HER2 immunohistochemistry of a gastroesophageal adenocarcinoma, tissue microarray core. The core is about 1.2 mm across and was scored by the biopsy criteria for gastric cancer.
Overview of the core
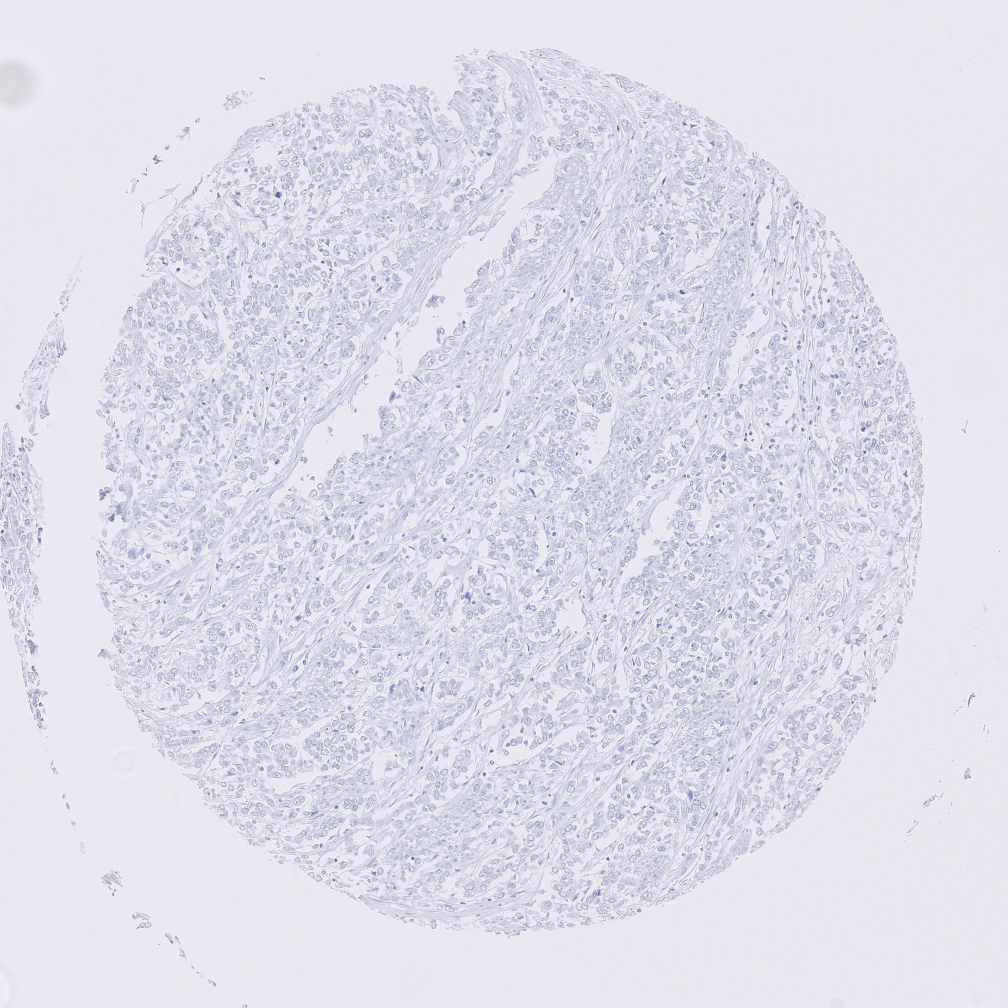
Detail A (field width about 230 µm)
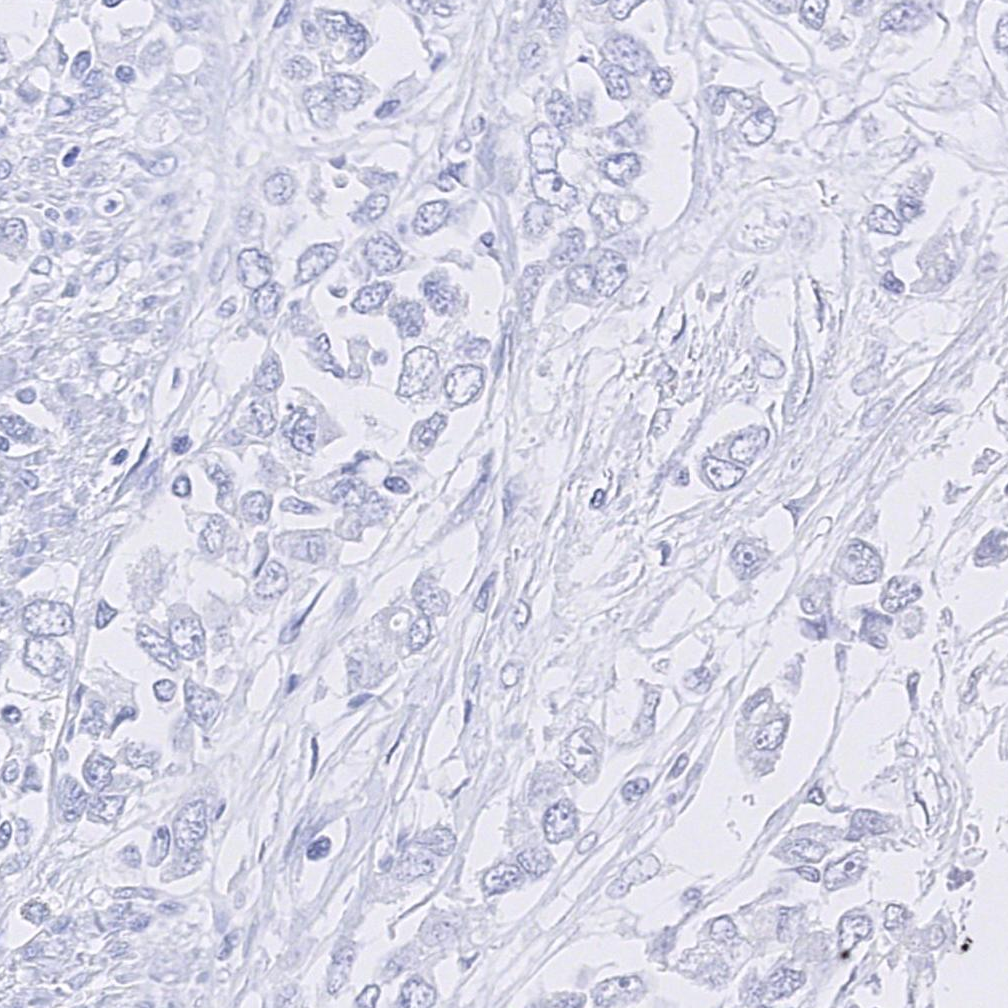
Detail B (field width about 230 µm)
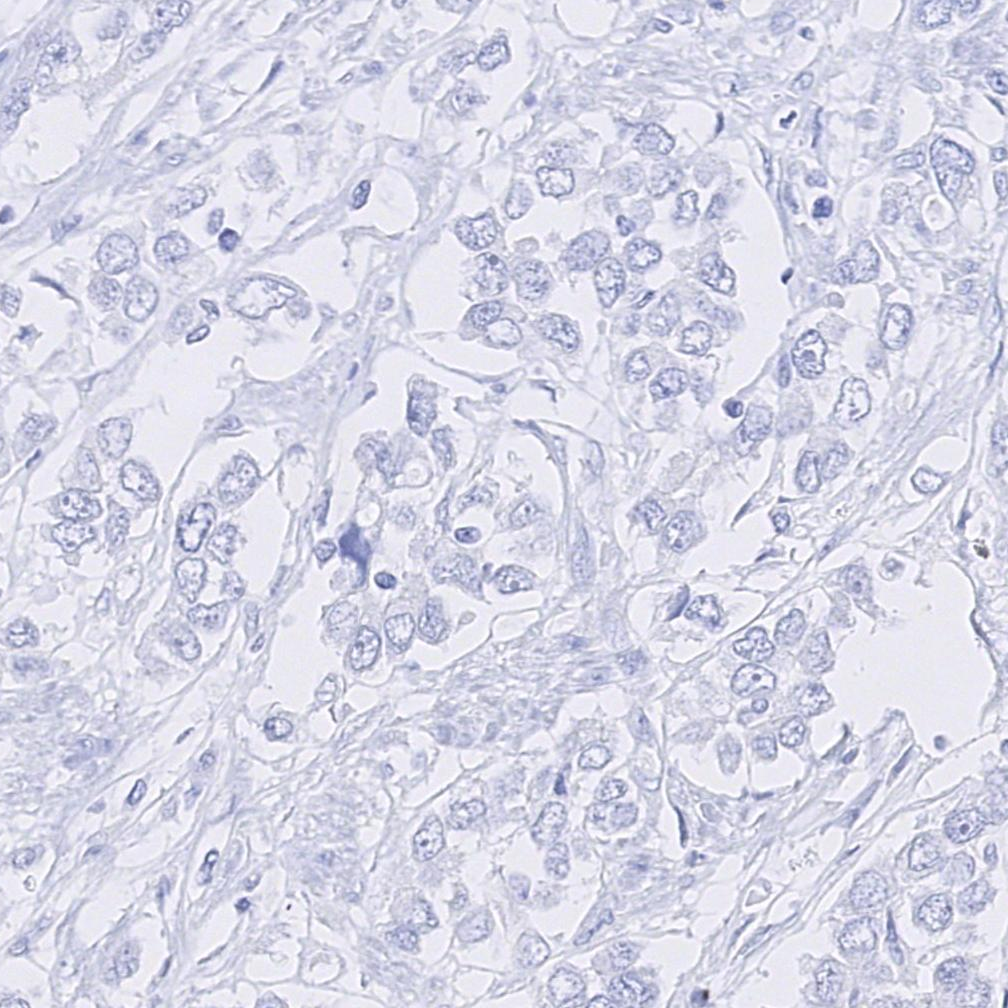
{"her2_ihc_score": "0", "interpretation": "negative"}